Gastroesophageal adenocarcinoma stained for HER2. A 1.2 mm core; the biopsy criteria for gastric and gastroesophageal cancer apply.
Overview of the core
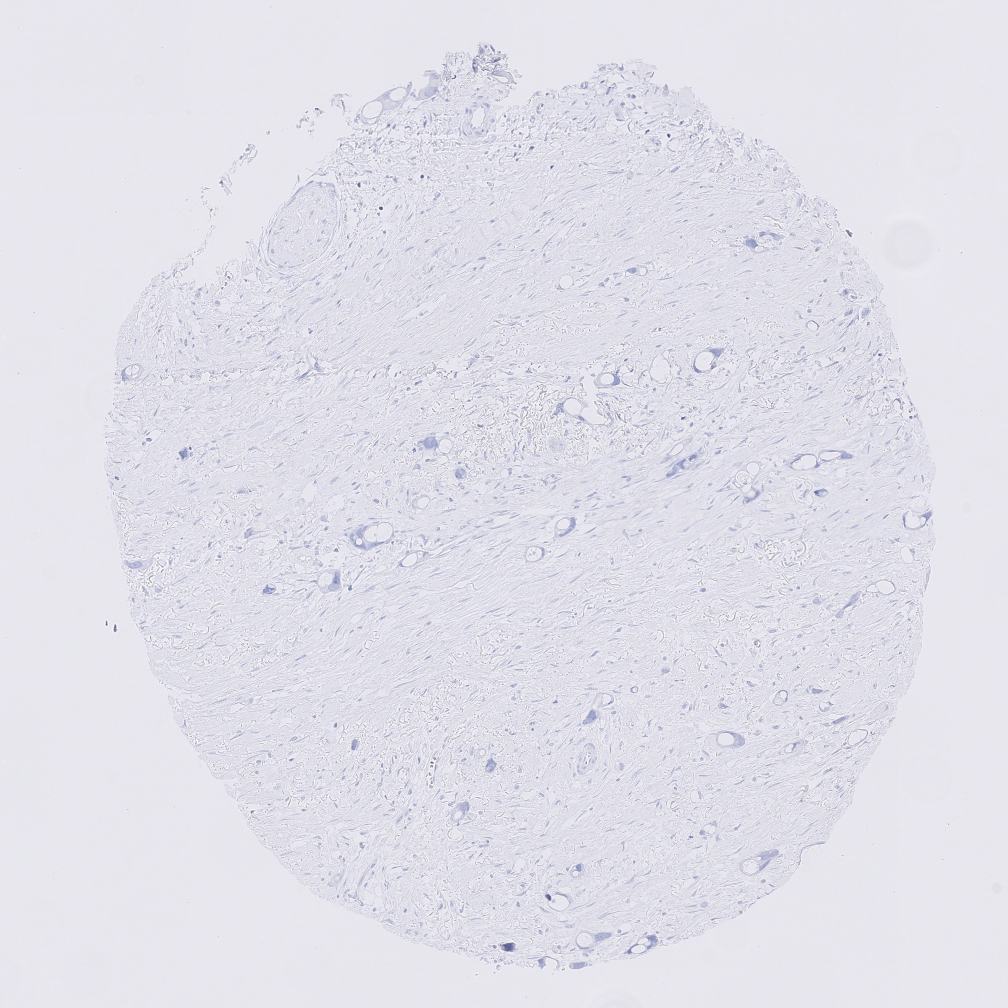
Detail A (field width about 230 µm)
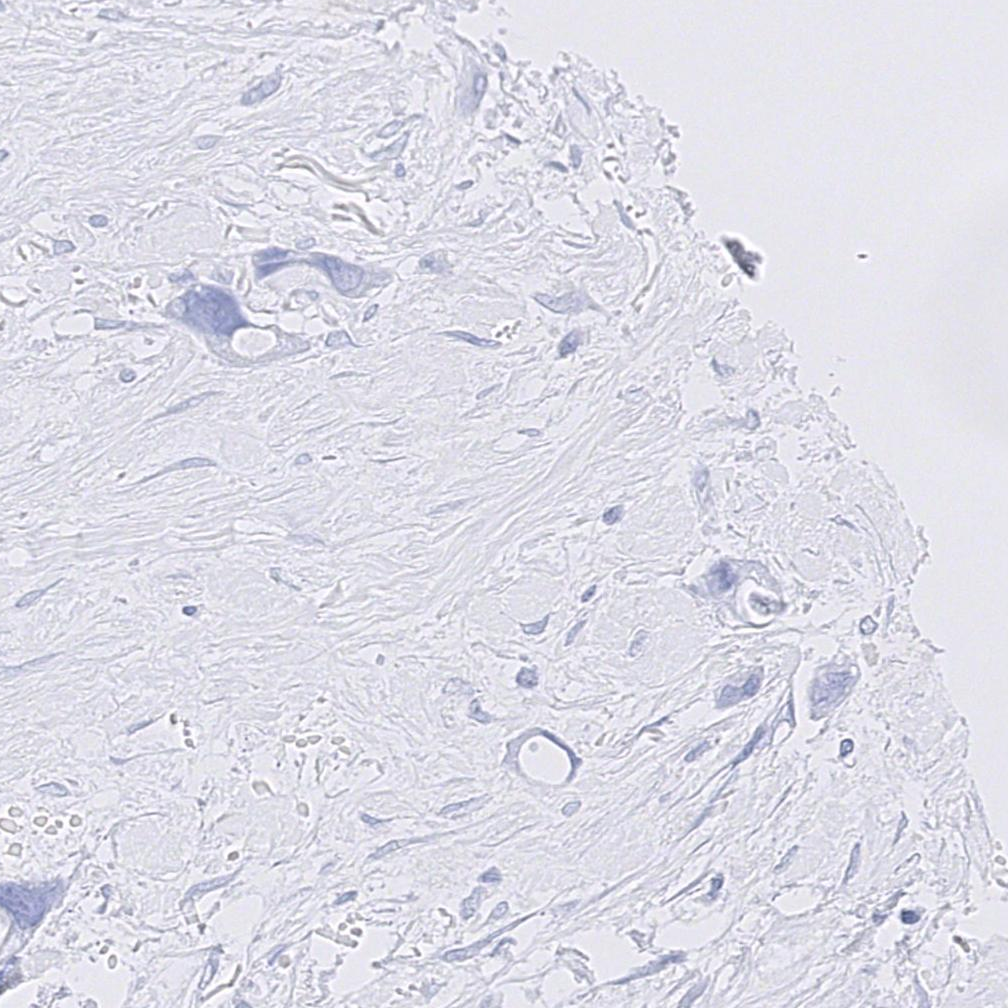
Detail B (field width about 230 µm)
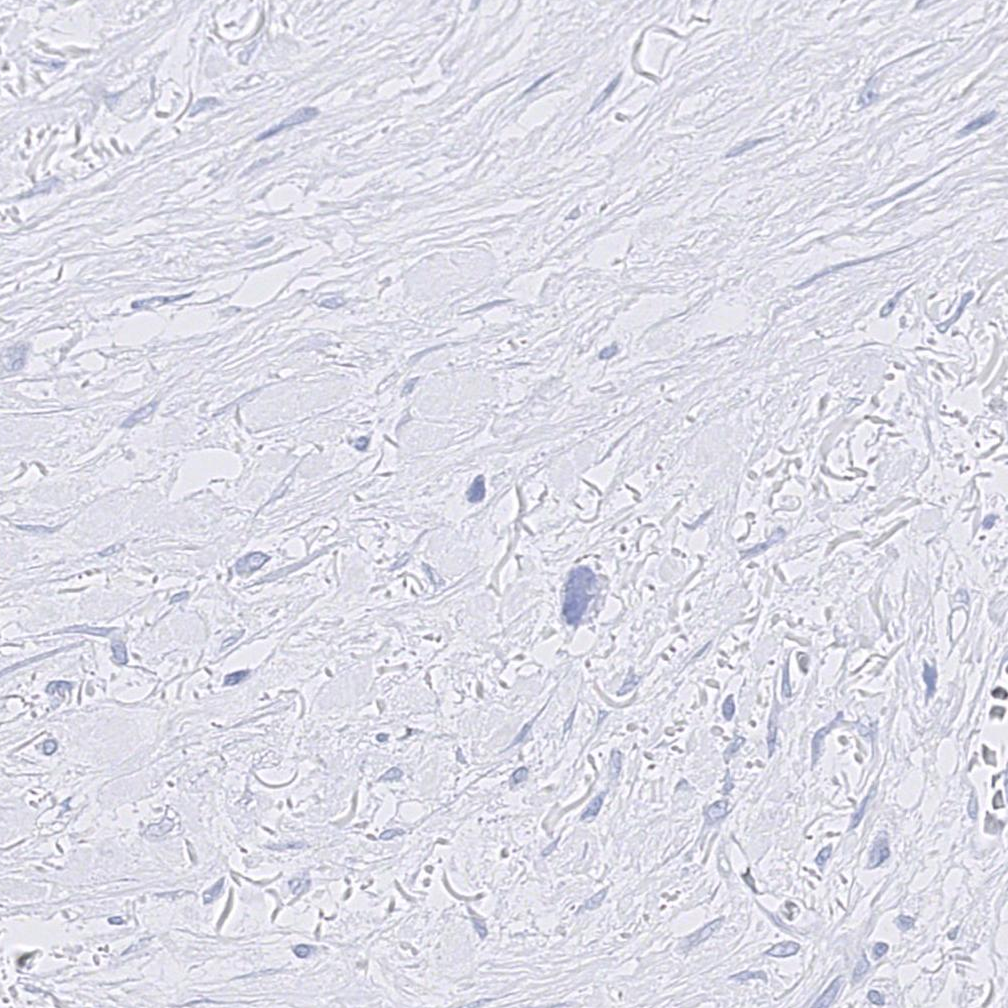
IHC score: 0
Interpretation: negative